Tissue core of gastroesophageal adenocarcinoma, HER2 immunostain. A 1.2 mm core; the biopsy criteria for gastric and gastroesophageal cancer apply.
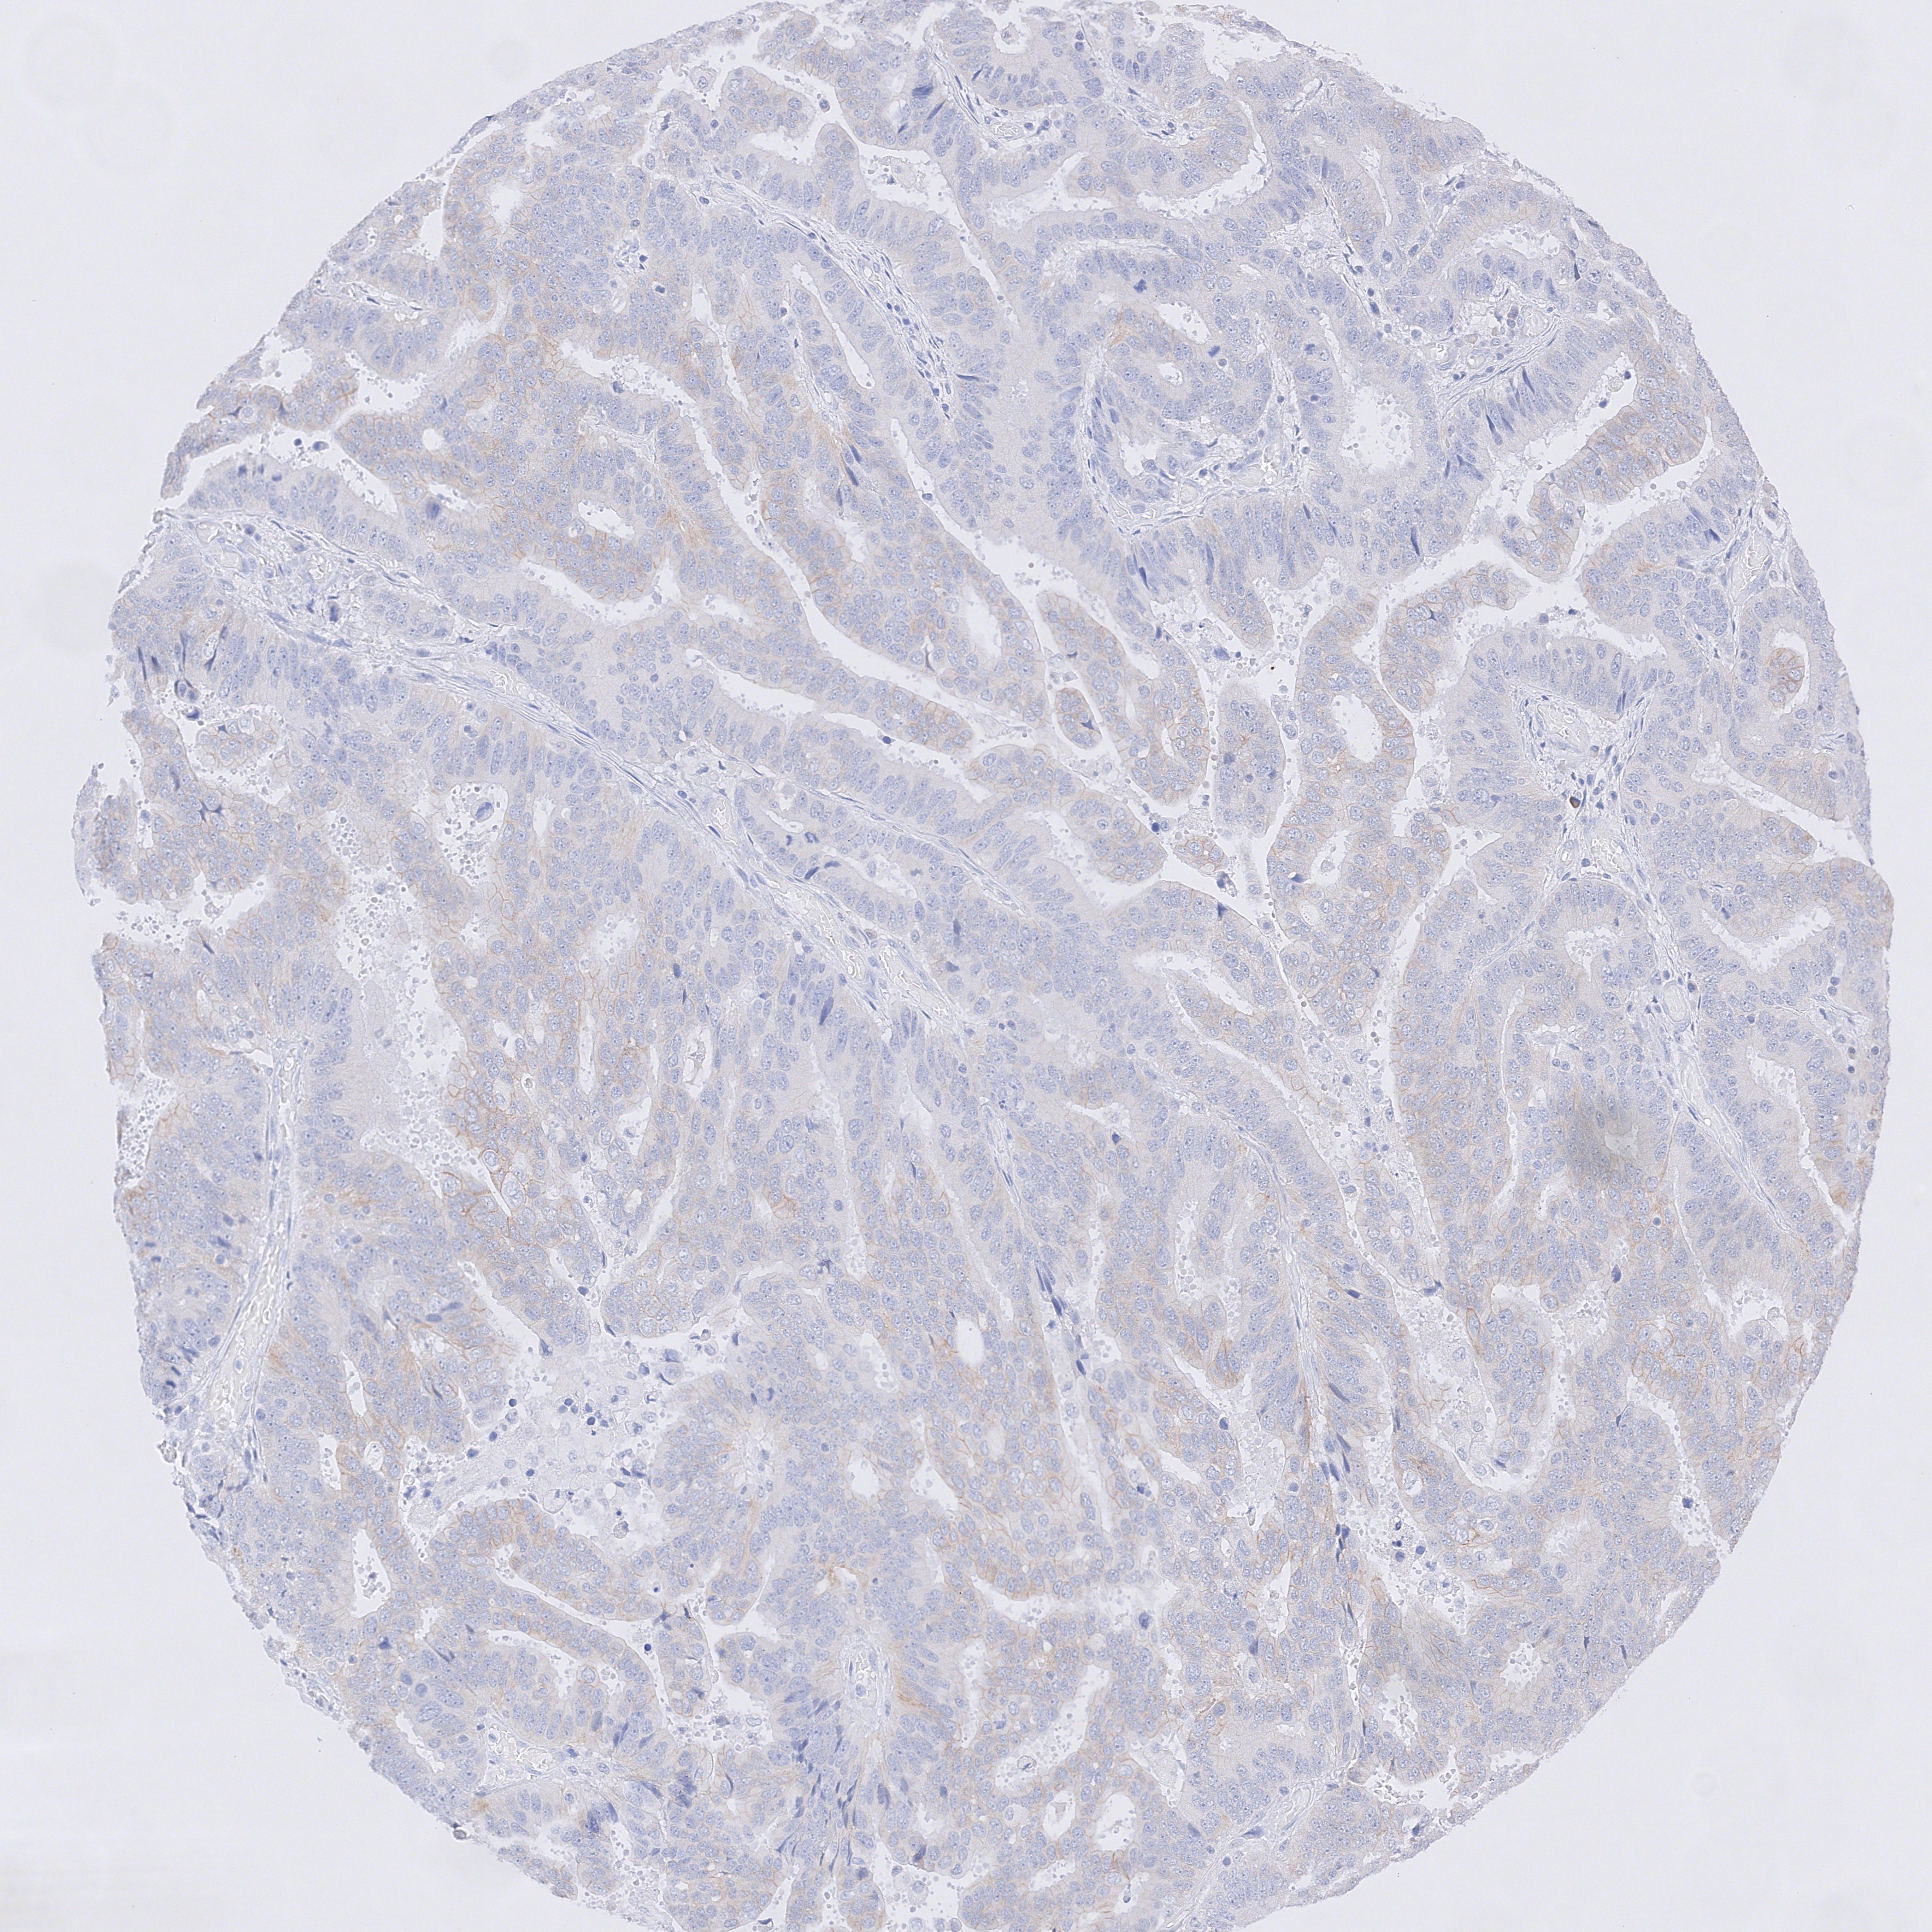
This core's HER2 status is negative.